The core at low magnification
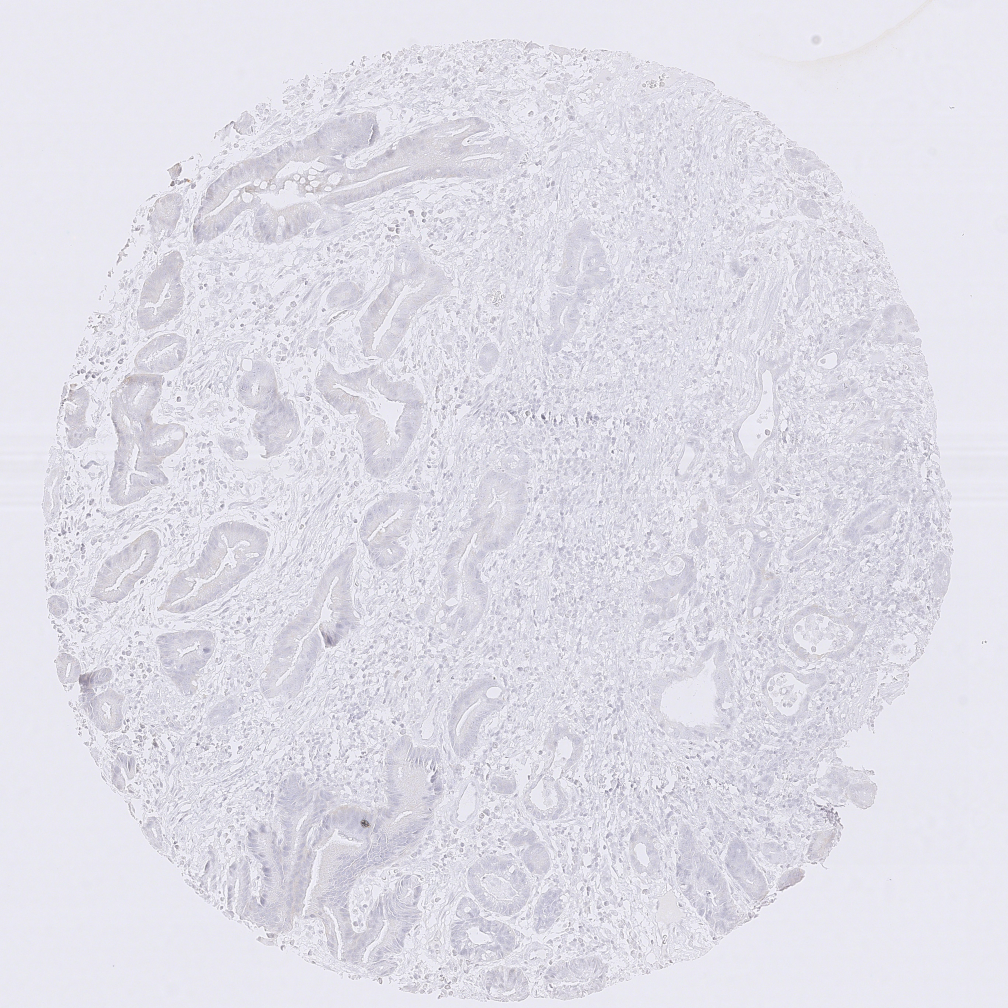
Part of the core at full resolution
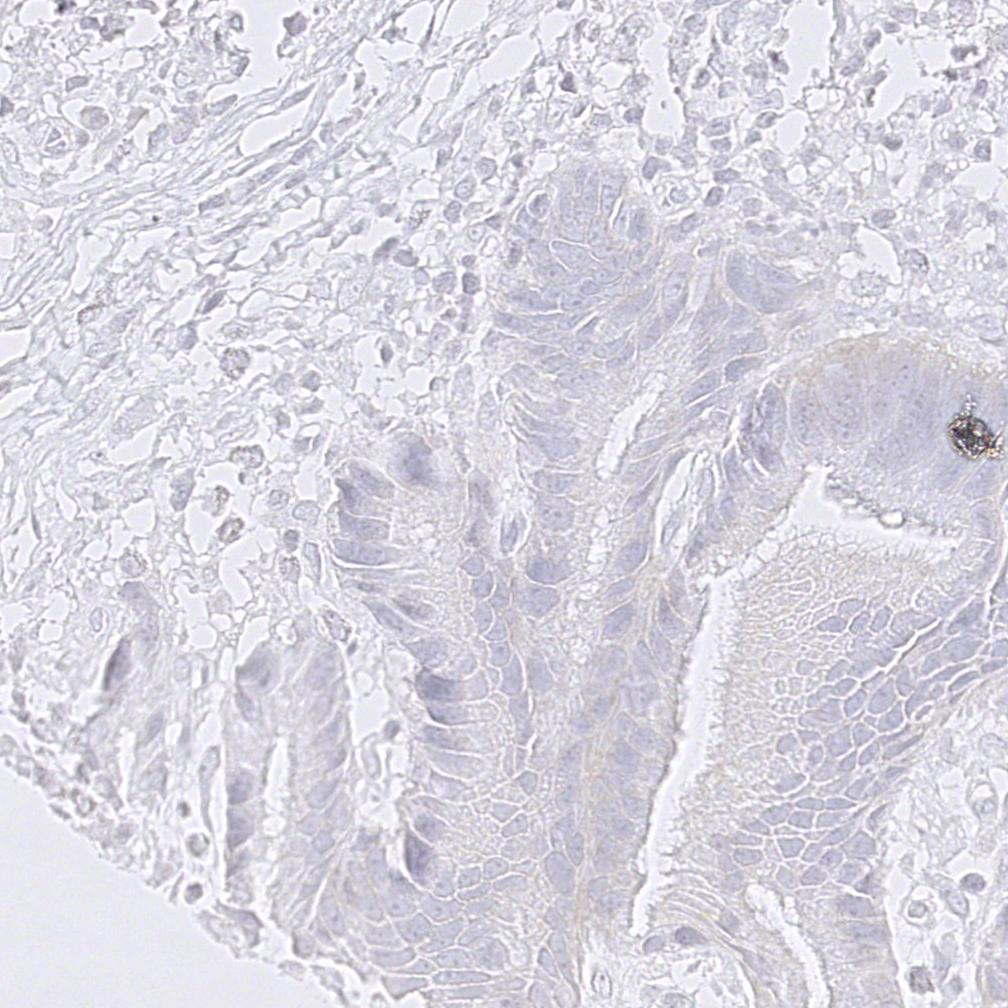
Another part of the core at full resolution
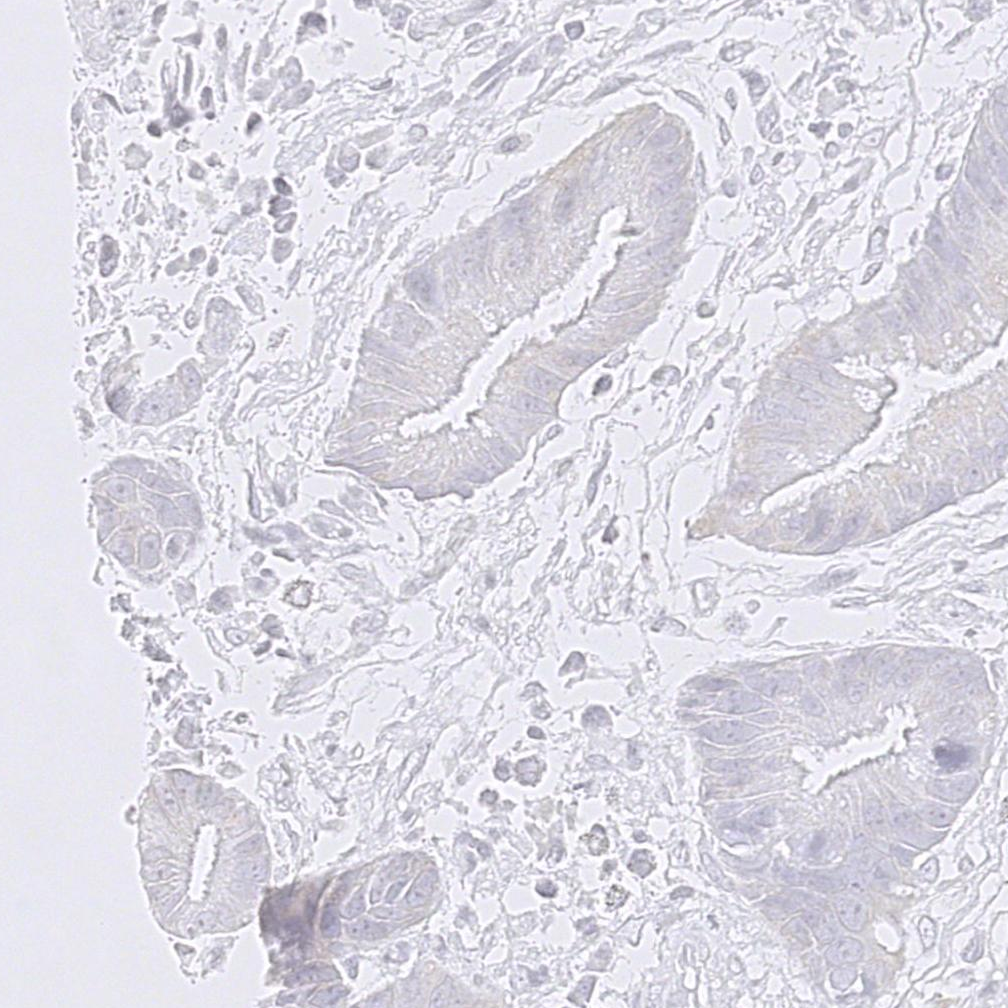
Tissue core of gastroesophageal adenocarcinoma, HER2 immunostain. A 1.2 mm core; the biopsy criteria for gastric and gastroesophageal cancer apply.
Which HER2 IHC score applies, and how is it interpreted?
IHC score: 0 (negative).